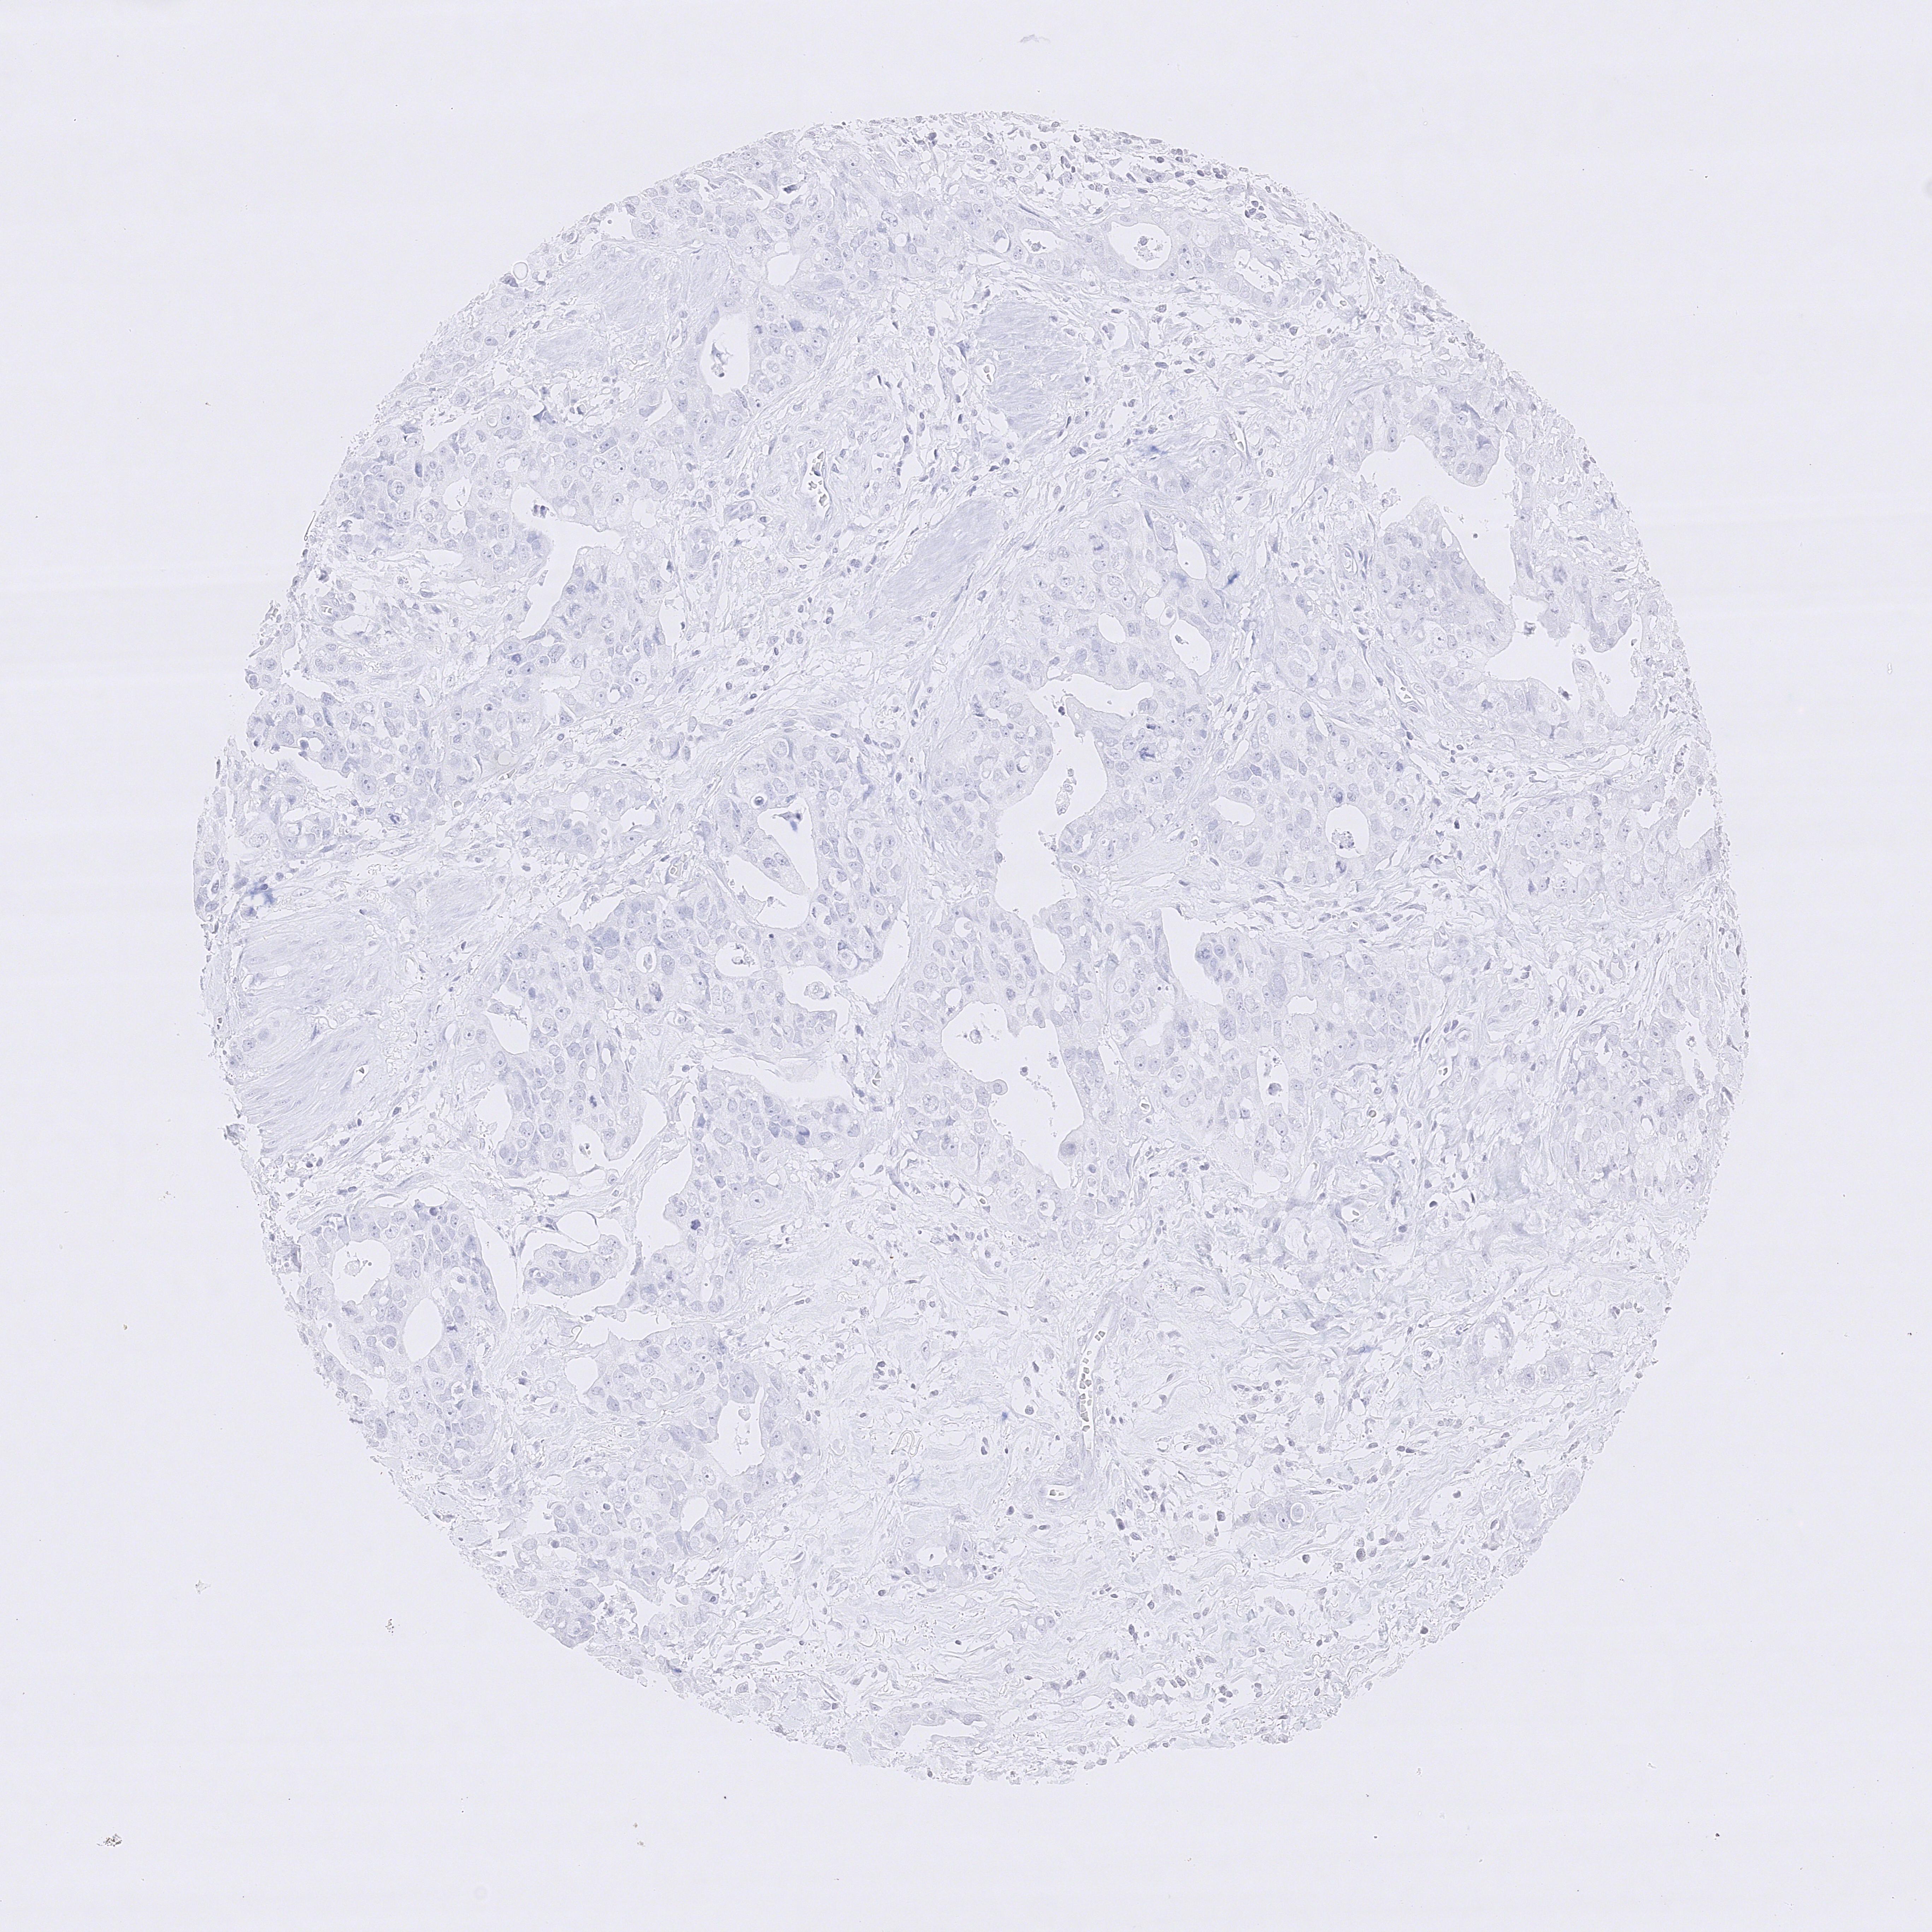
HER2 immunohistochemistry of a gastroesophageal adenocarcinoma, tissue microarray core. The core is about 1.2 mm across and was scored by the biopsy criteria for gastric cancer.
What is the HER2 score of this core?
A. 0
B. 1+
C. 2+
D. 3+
A. 0